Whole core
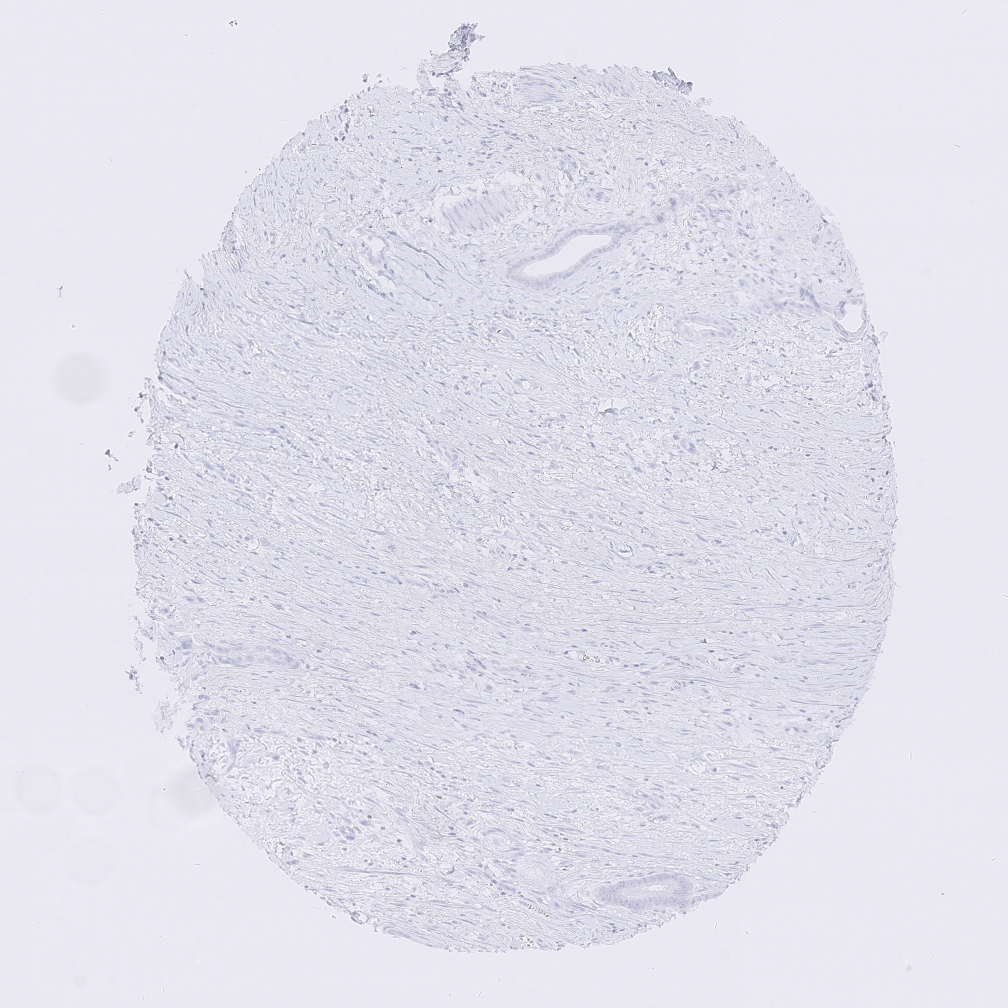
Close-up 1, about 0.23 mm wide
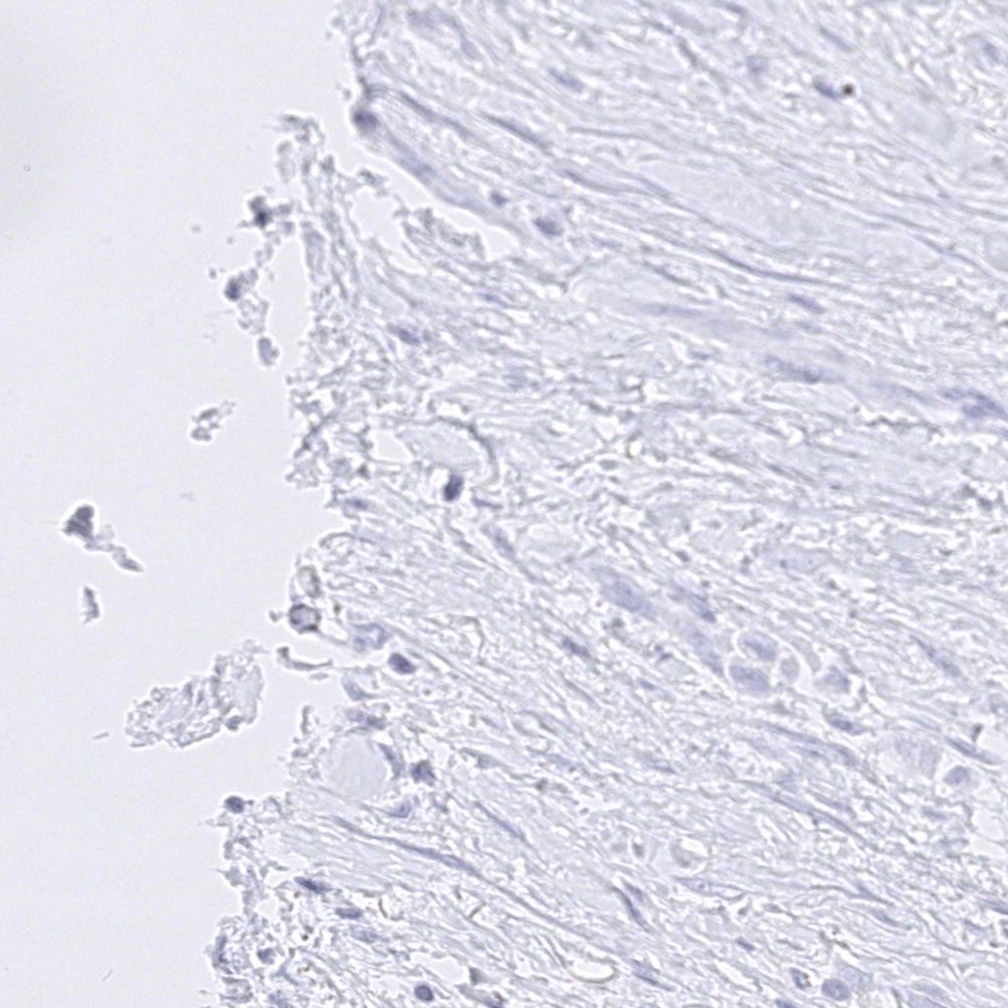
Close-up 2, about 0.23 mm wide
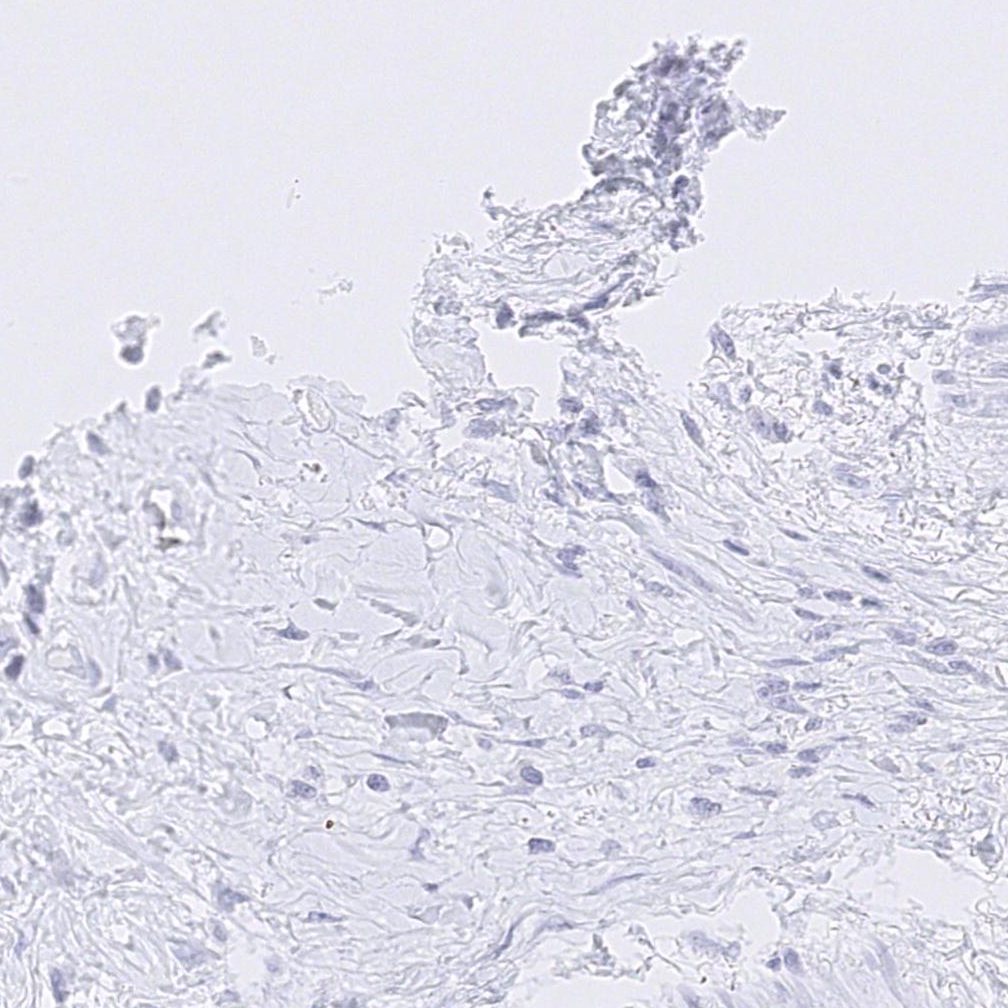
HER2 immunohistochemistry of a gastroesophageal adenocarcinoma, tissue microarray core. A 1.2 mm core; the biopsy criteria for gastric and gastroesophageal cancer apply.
IHC score: 0
Interpretation: negative